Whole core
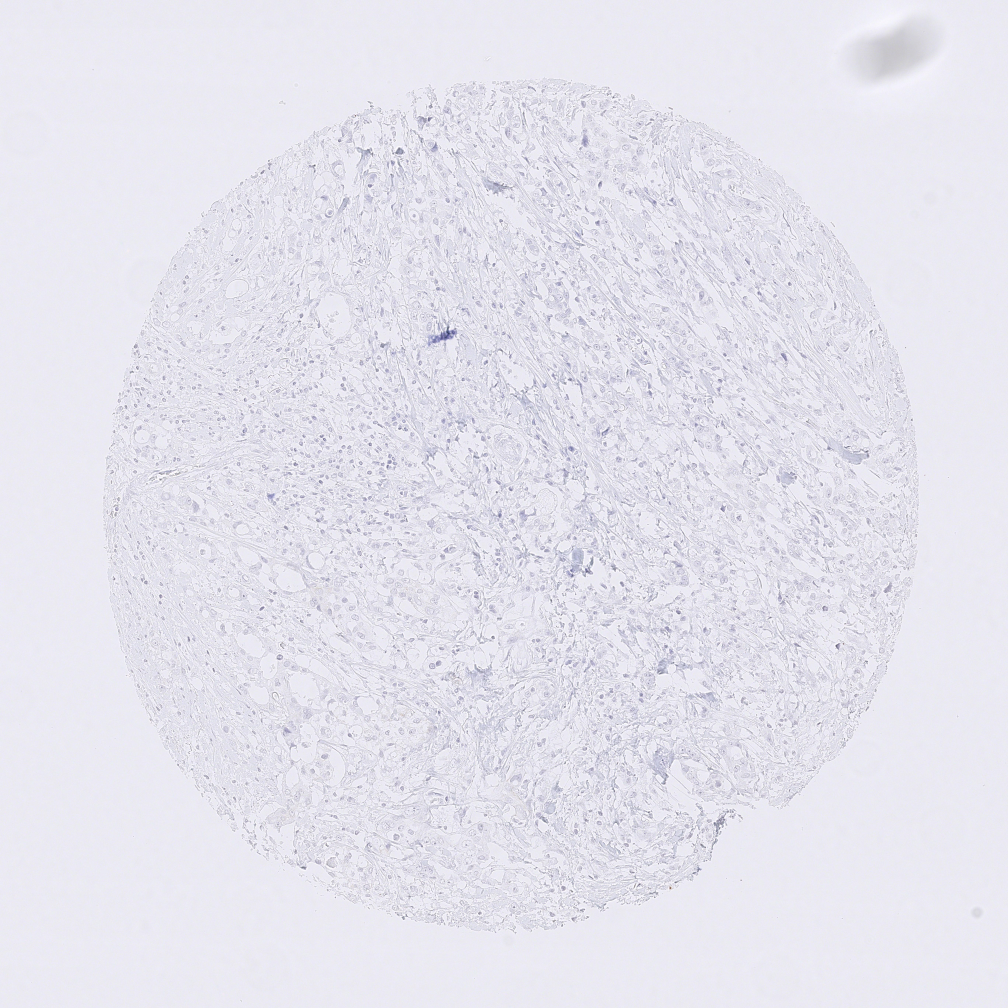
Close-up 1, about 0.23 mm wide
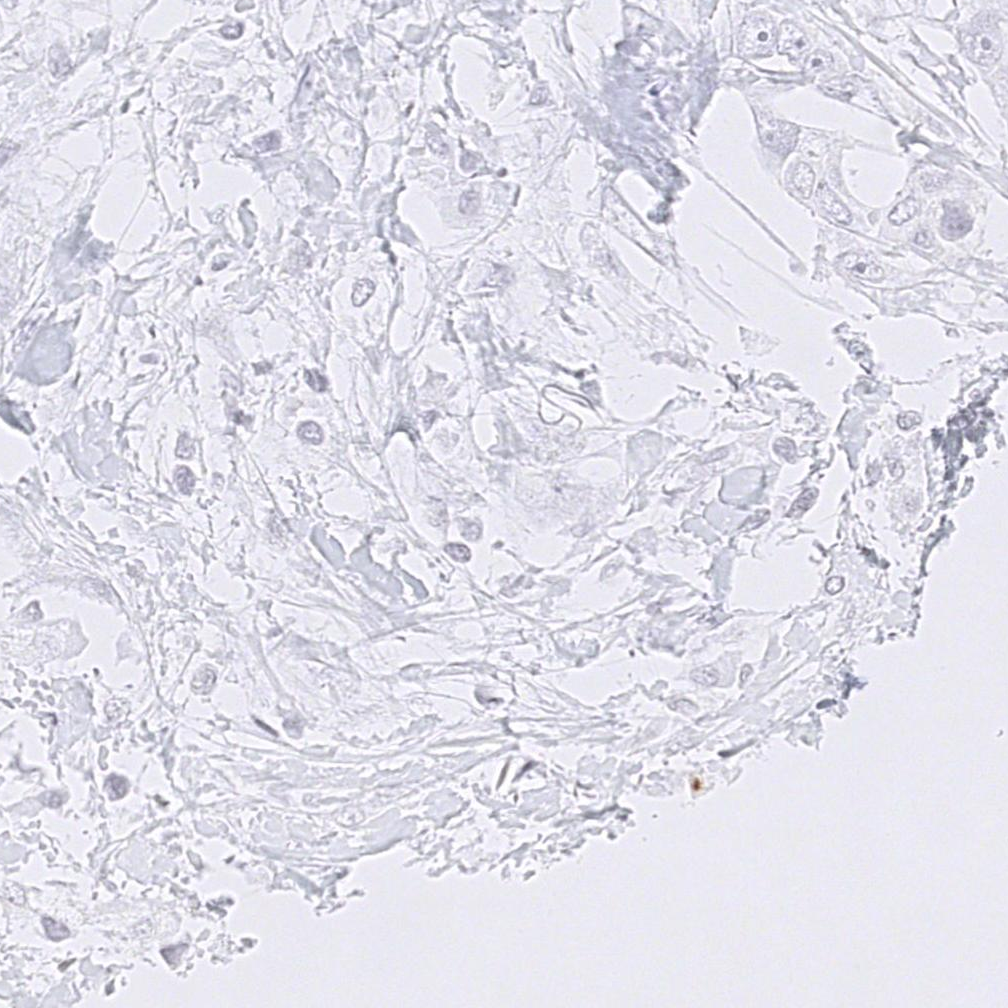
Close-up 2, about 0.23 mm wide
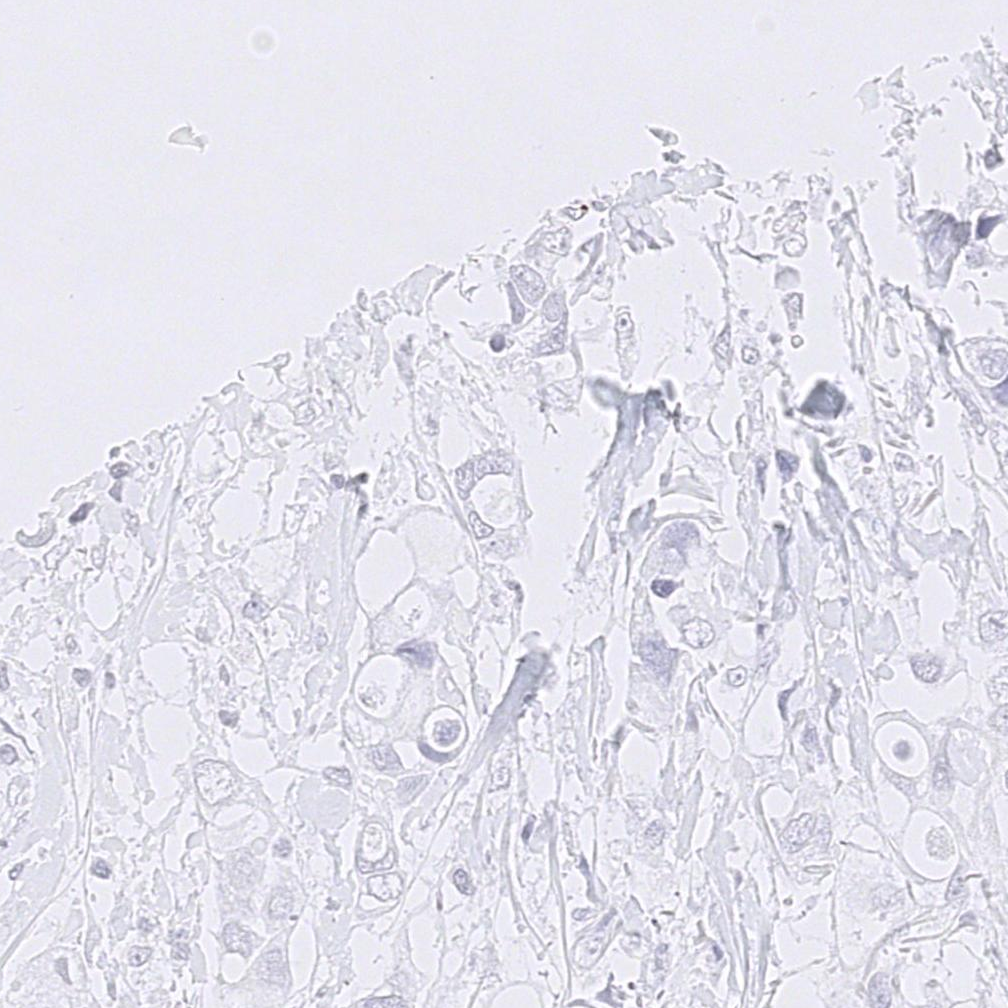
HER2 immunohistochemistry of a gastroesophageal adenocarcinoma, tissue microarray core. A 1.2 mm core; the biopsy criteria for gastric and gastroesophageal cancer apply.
HER2 score: 0
Interpretation: negative